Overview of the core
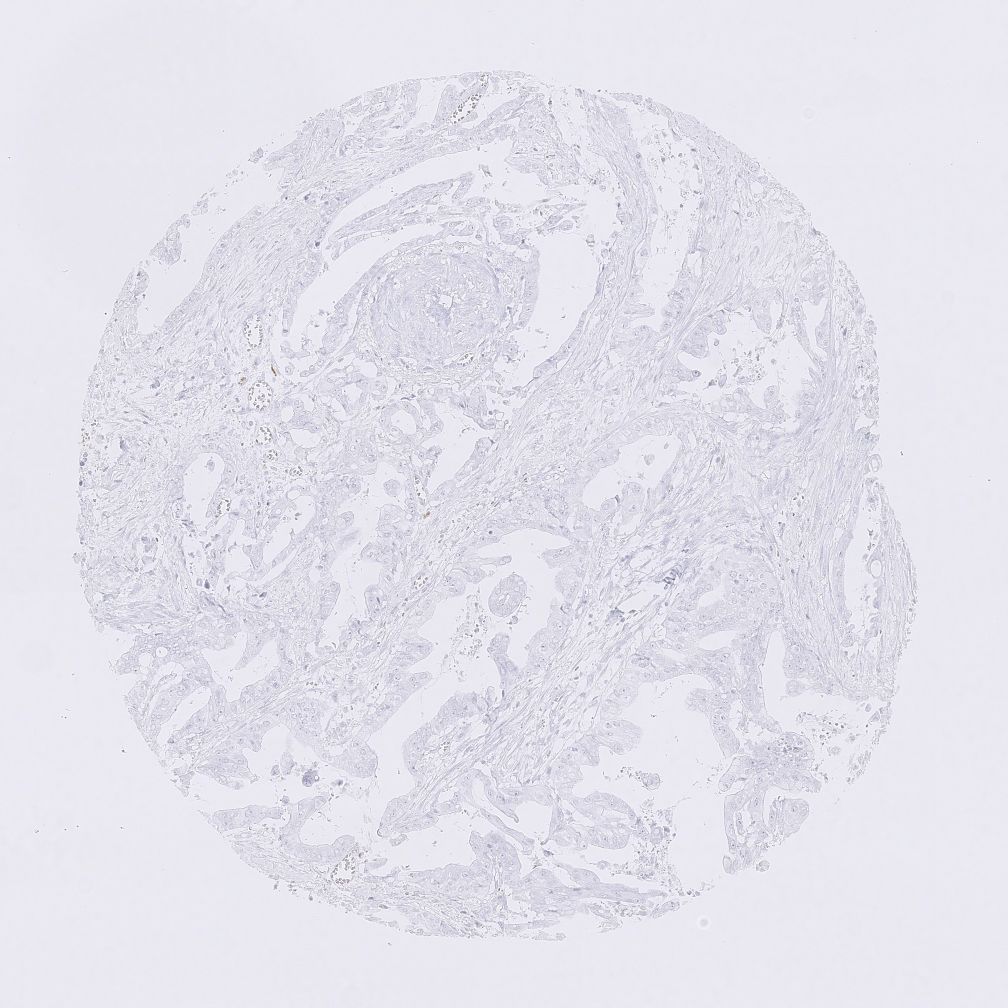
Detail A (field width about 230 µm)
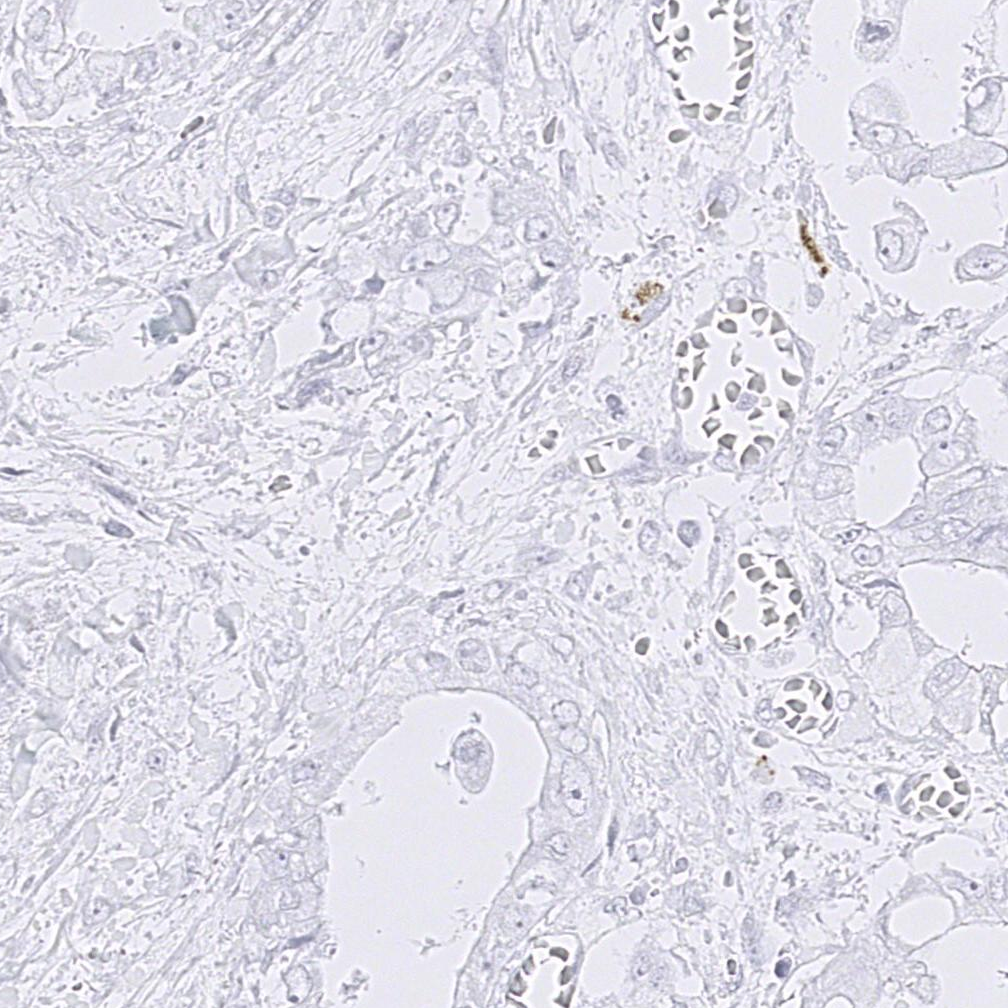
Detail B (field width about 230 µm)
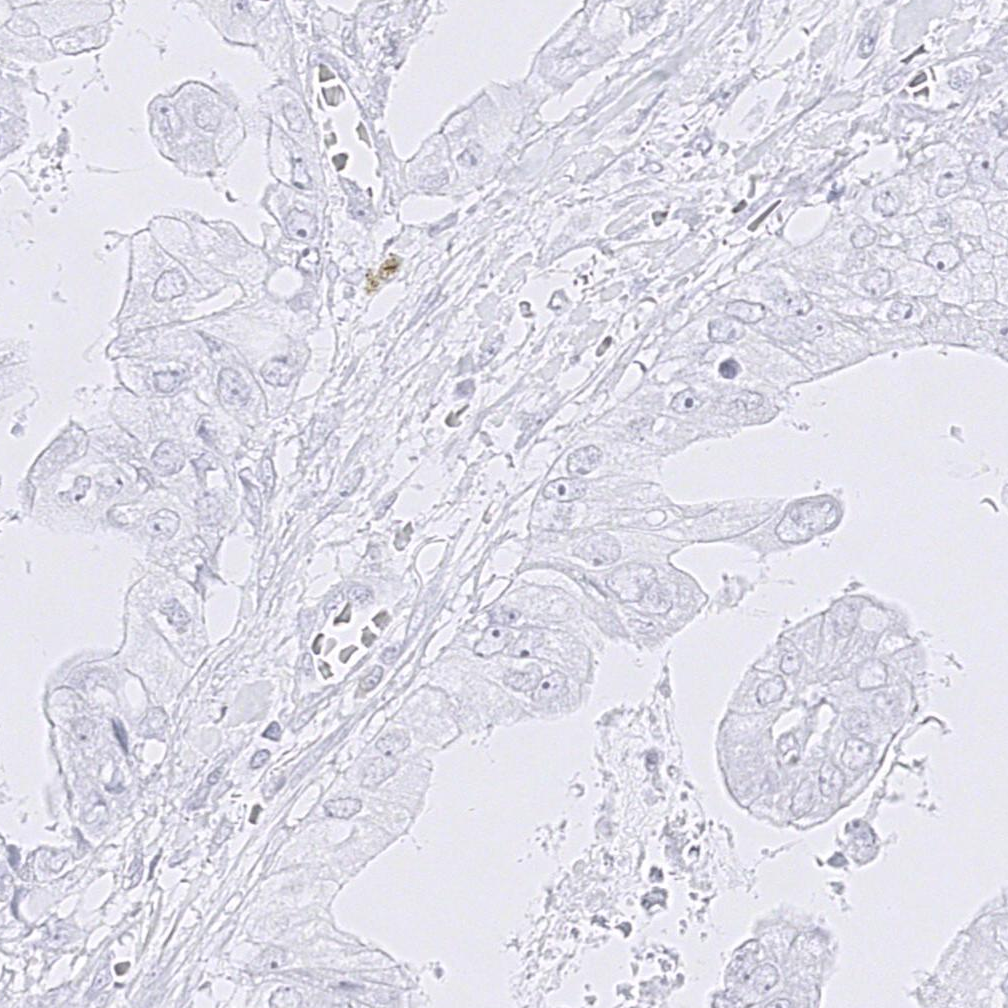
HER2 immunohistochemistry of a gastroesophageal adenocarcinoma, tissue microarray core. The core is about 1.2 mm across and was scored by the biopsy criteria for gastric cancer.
IHC score: 0
Interpretation: negative